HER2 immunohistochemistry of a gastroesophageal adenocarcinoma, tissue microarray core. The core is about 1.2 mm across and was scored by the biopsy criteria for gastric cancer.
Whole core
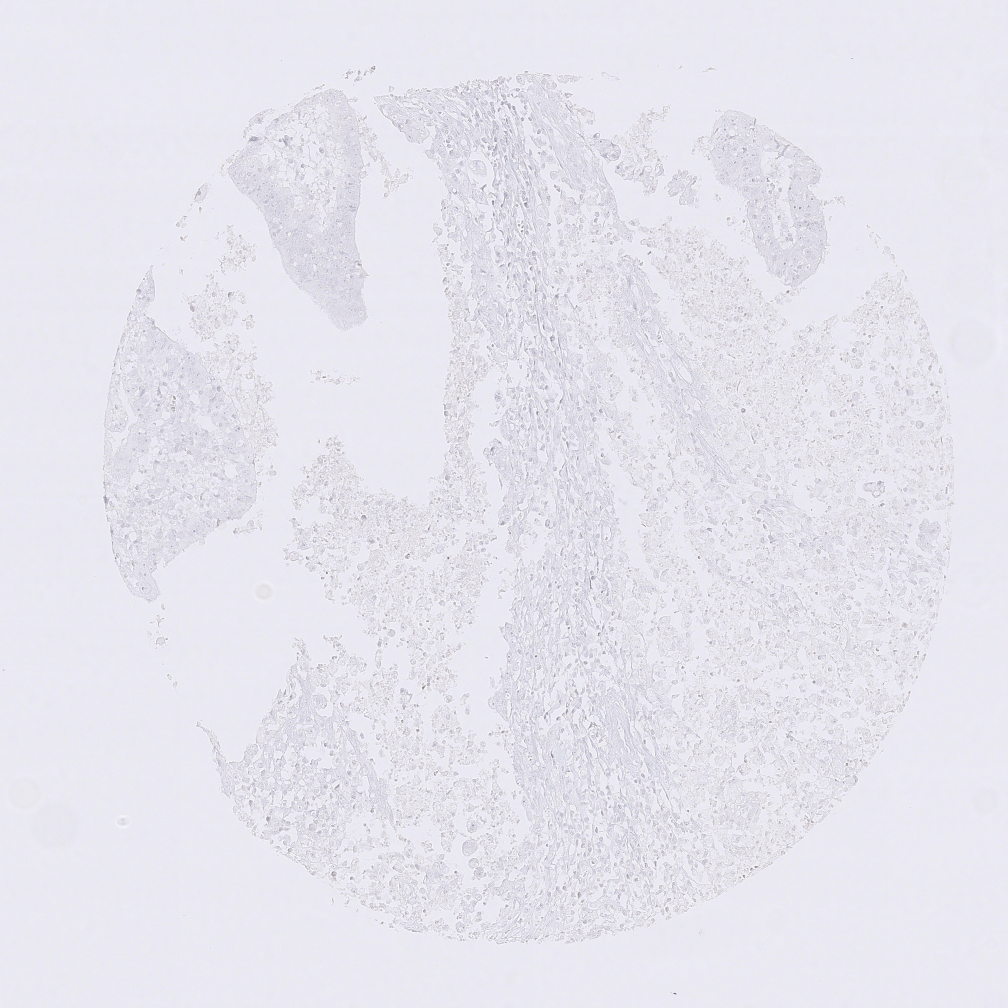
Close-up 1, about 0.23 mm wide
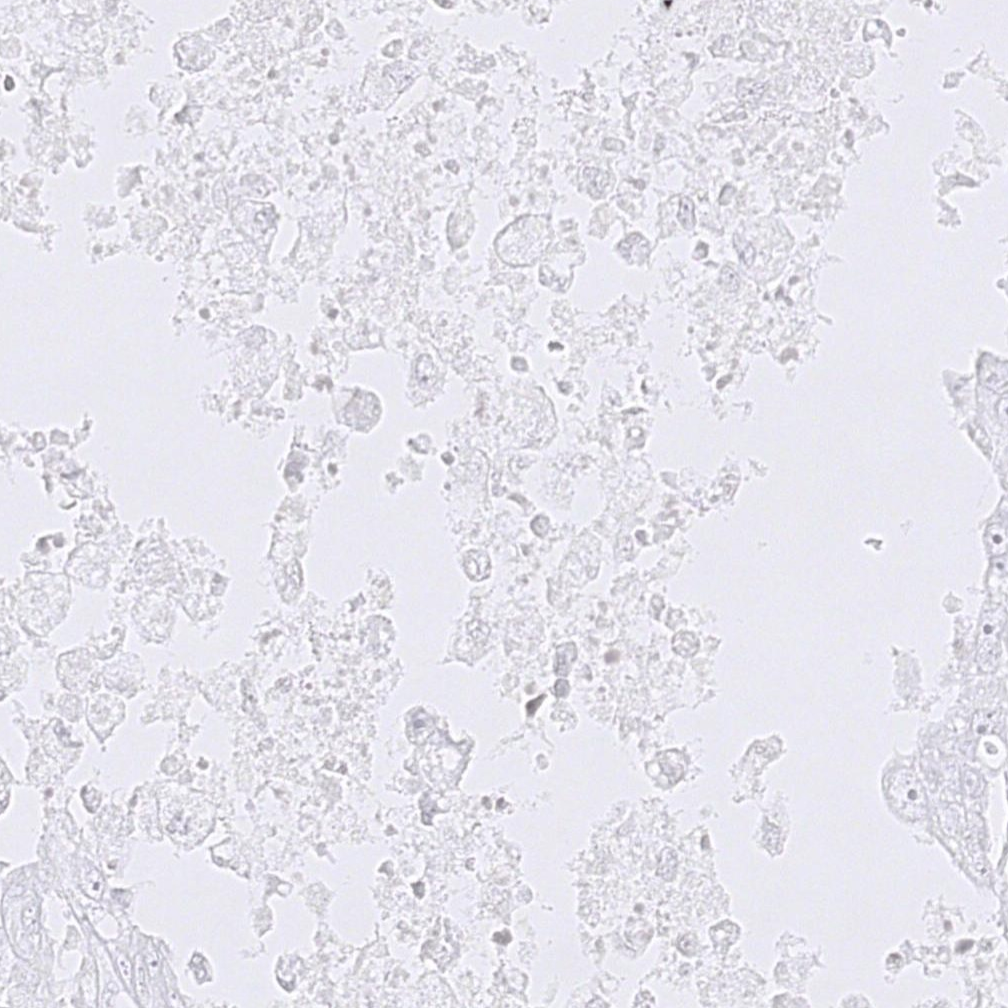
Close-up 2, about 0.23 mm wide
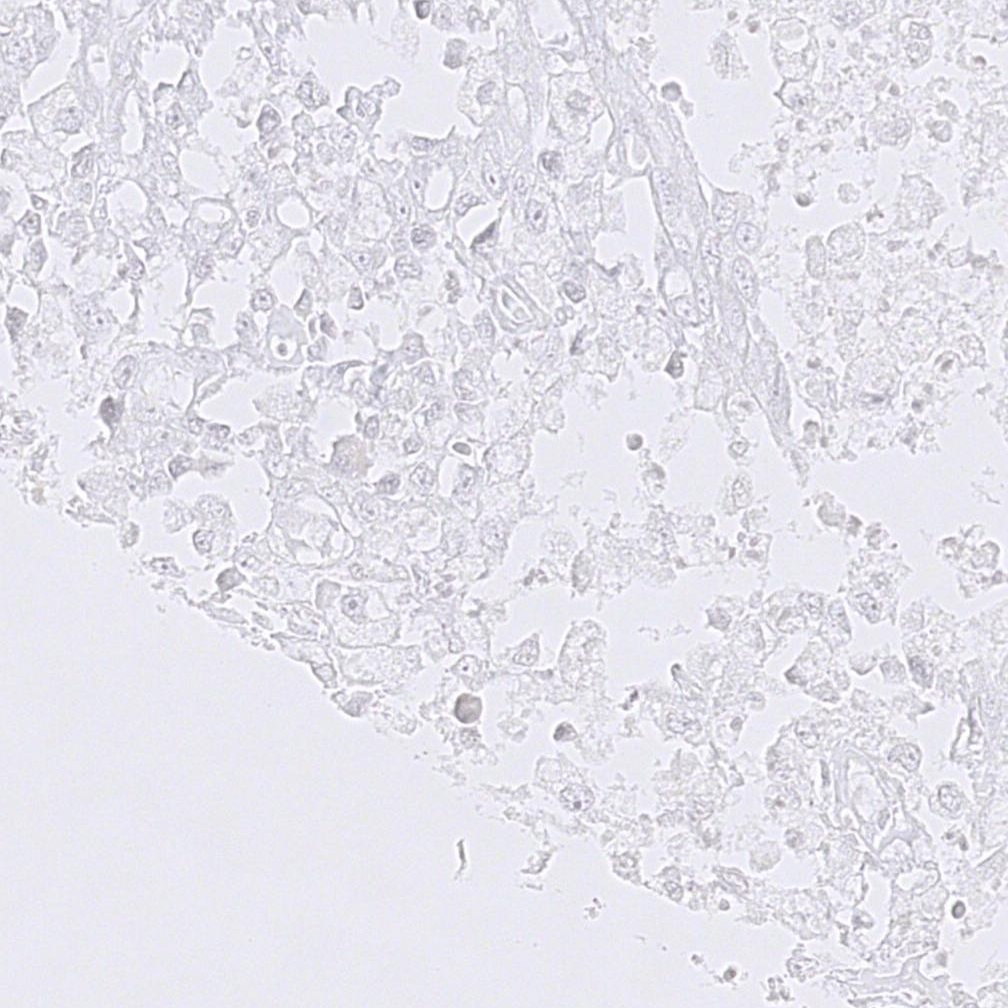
HER2 score: 0 (negative).